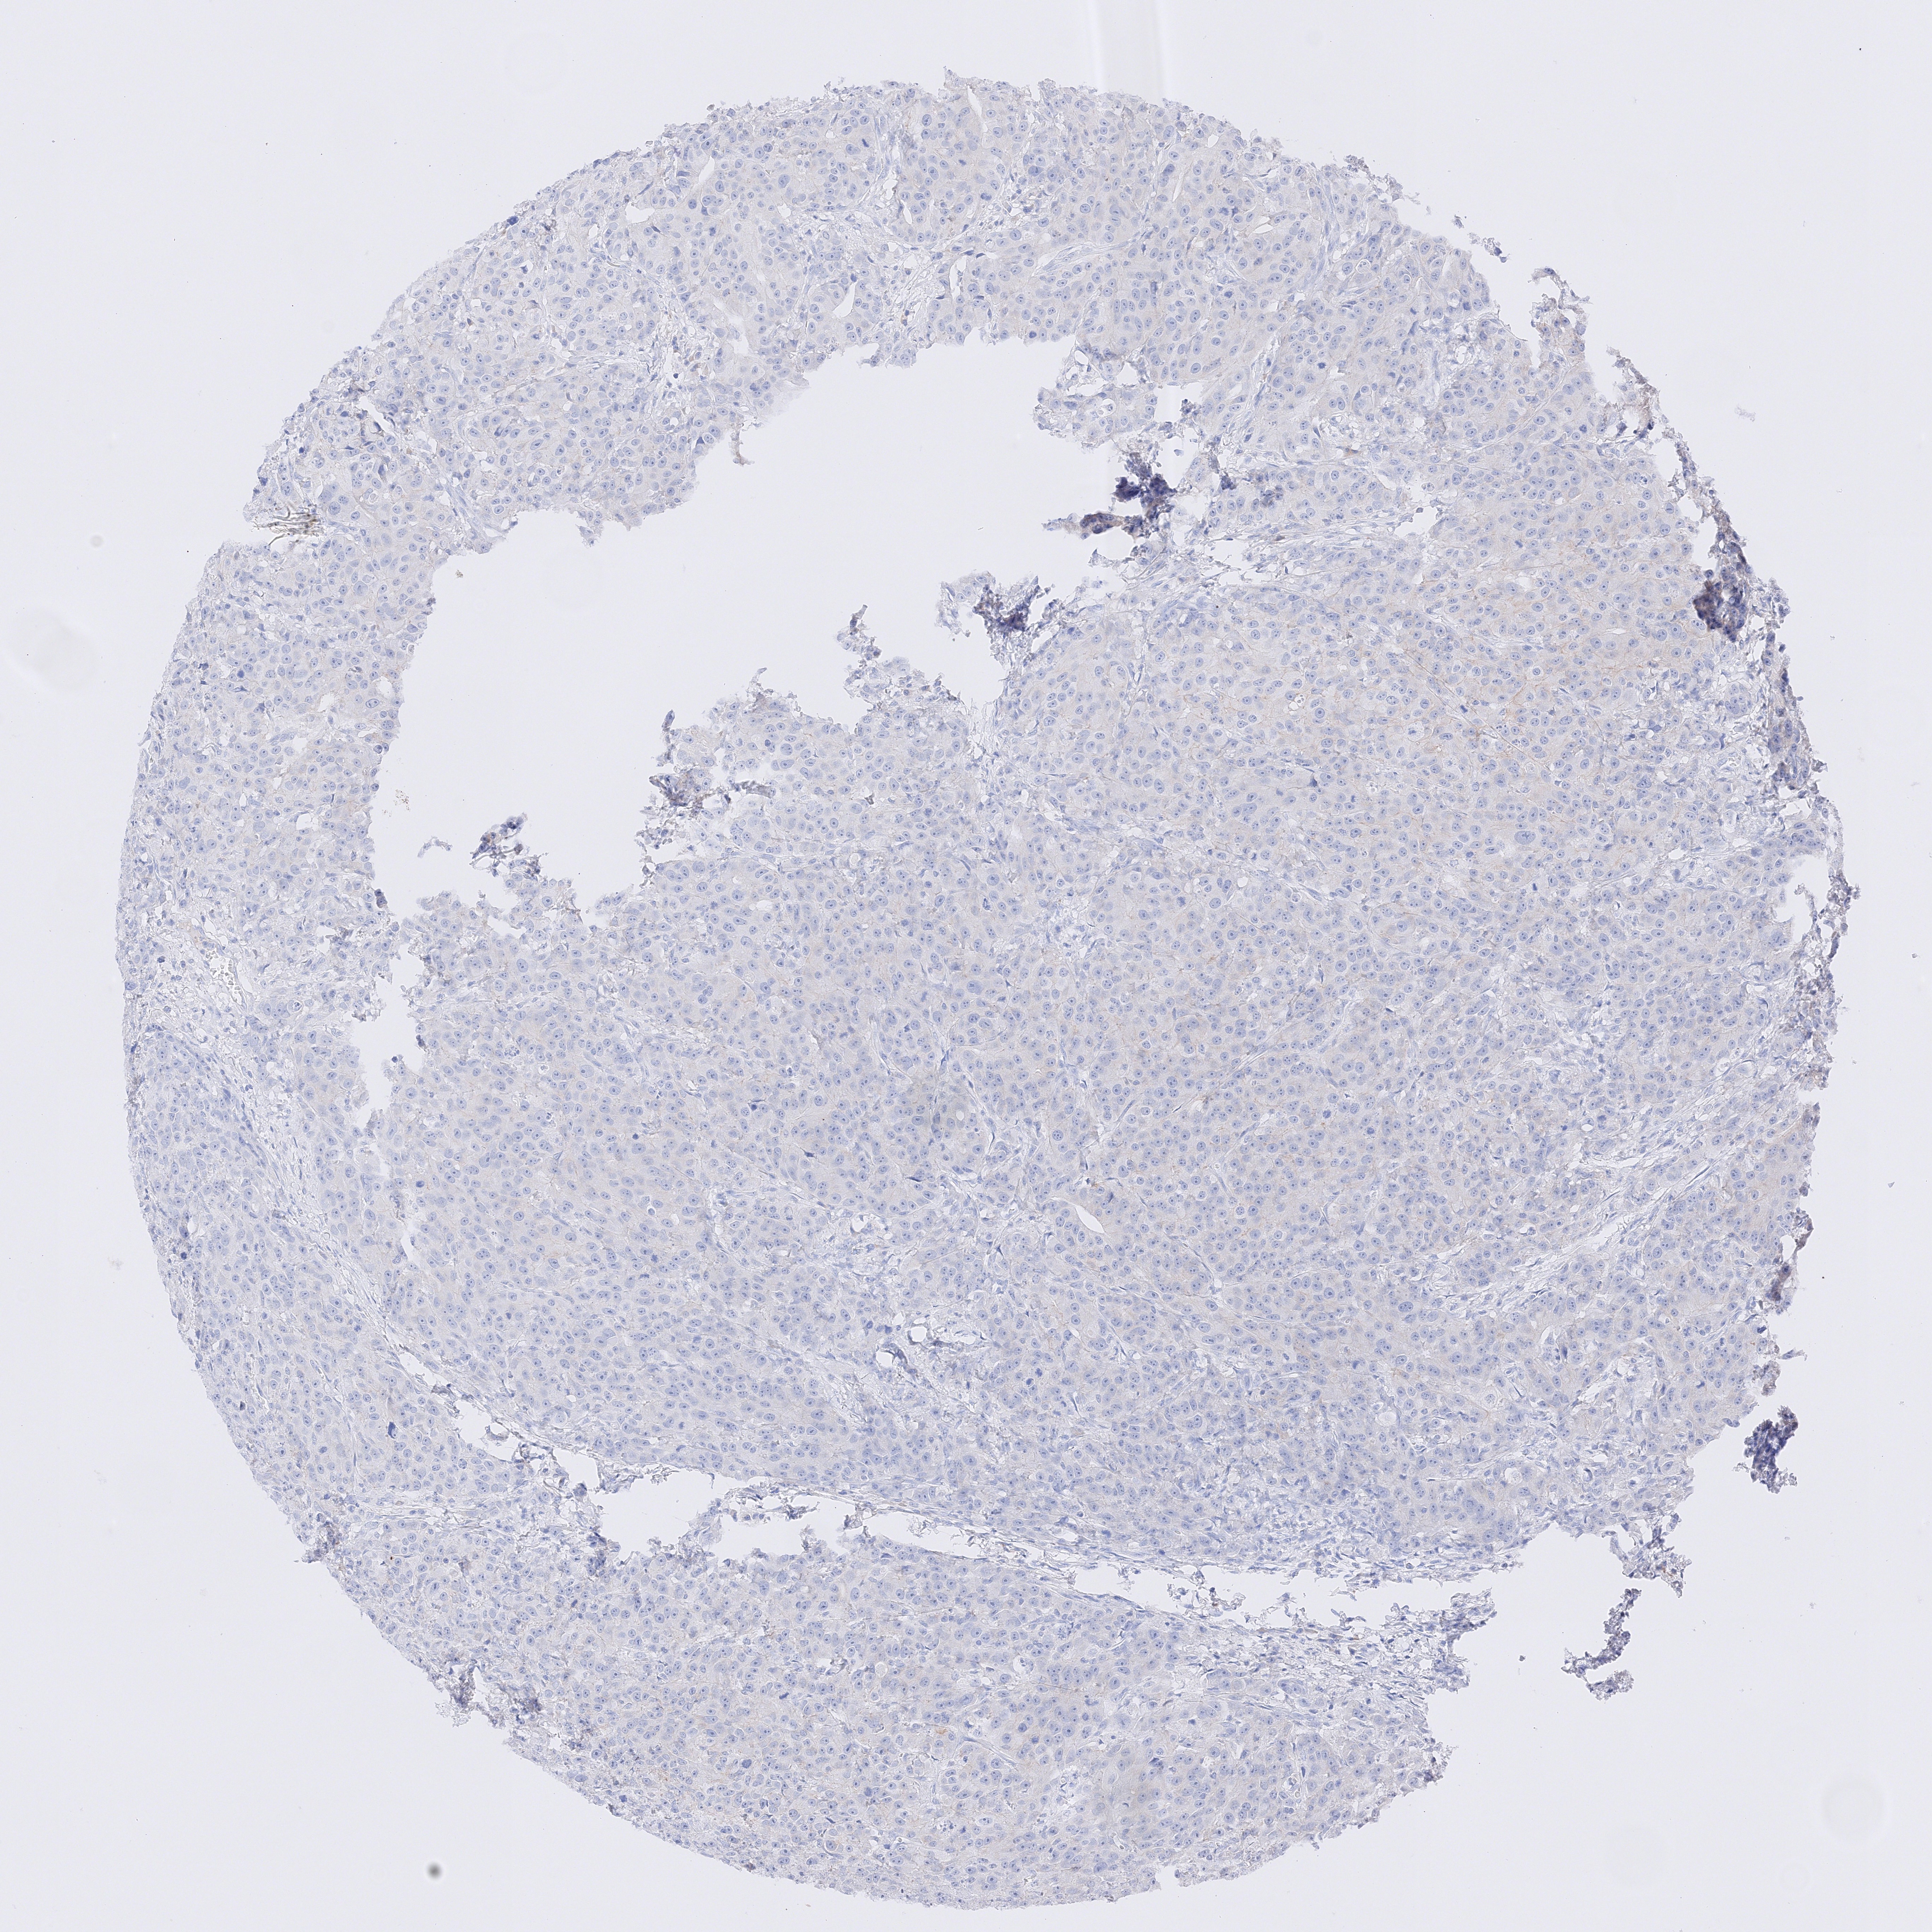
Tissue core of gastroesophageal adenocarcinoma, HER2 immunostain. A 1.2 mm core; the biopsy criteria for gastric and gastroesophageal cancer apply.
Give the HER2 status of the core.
HER2 status: negative.